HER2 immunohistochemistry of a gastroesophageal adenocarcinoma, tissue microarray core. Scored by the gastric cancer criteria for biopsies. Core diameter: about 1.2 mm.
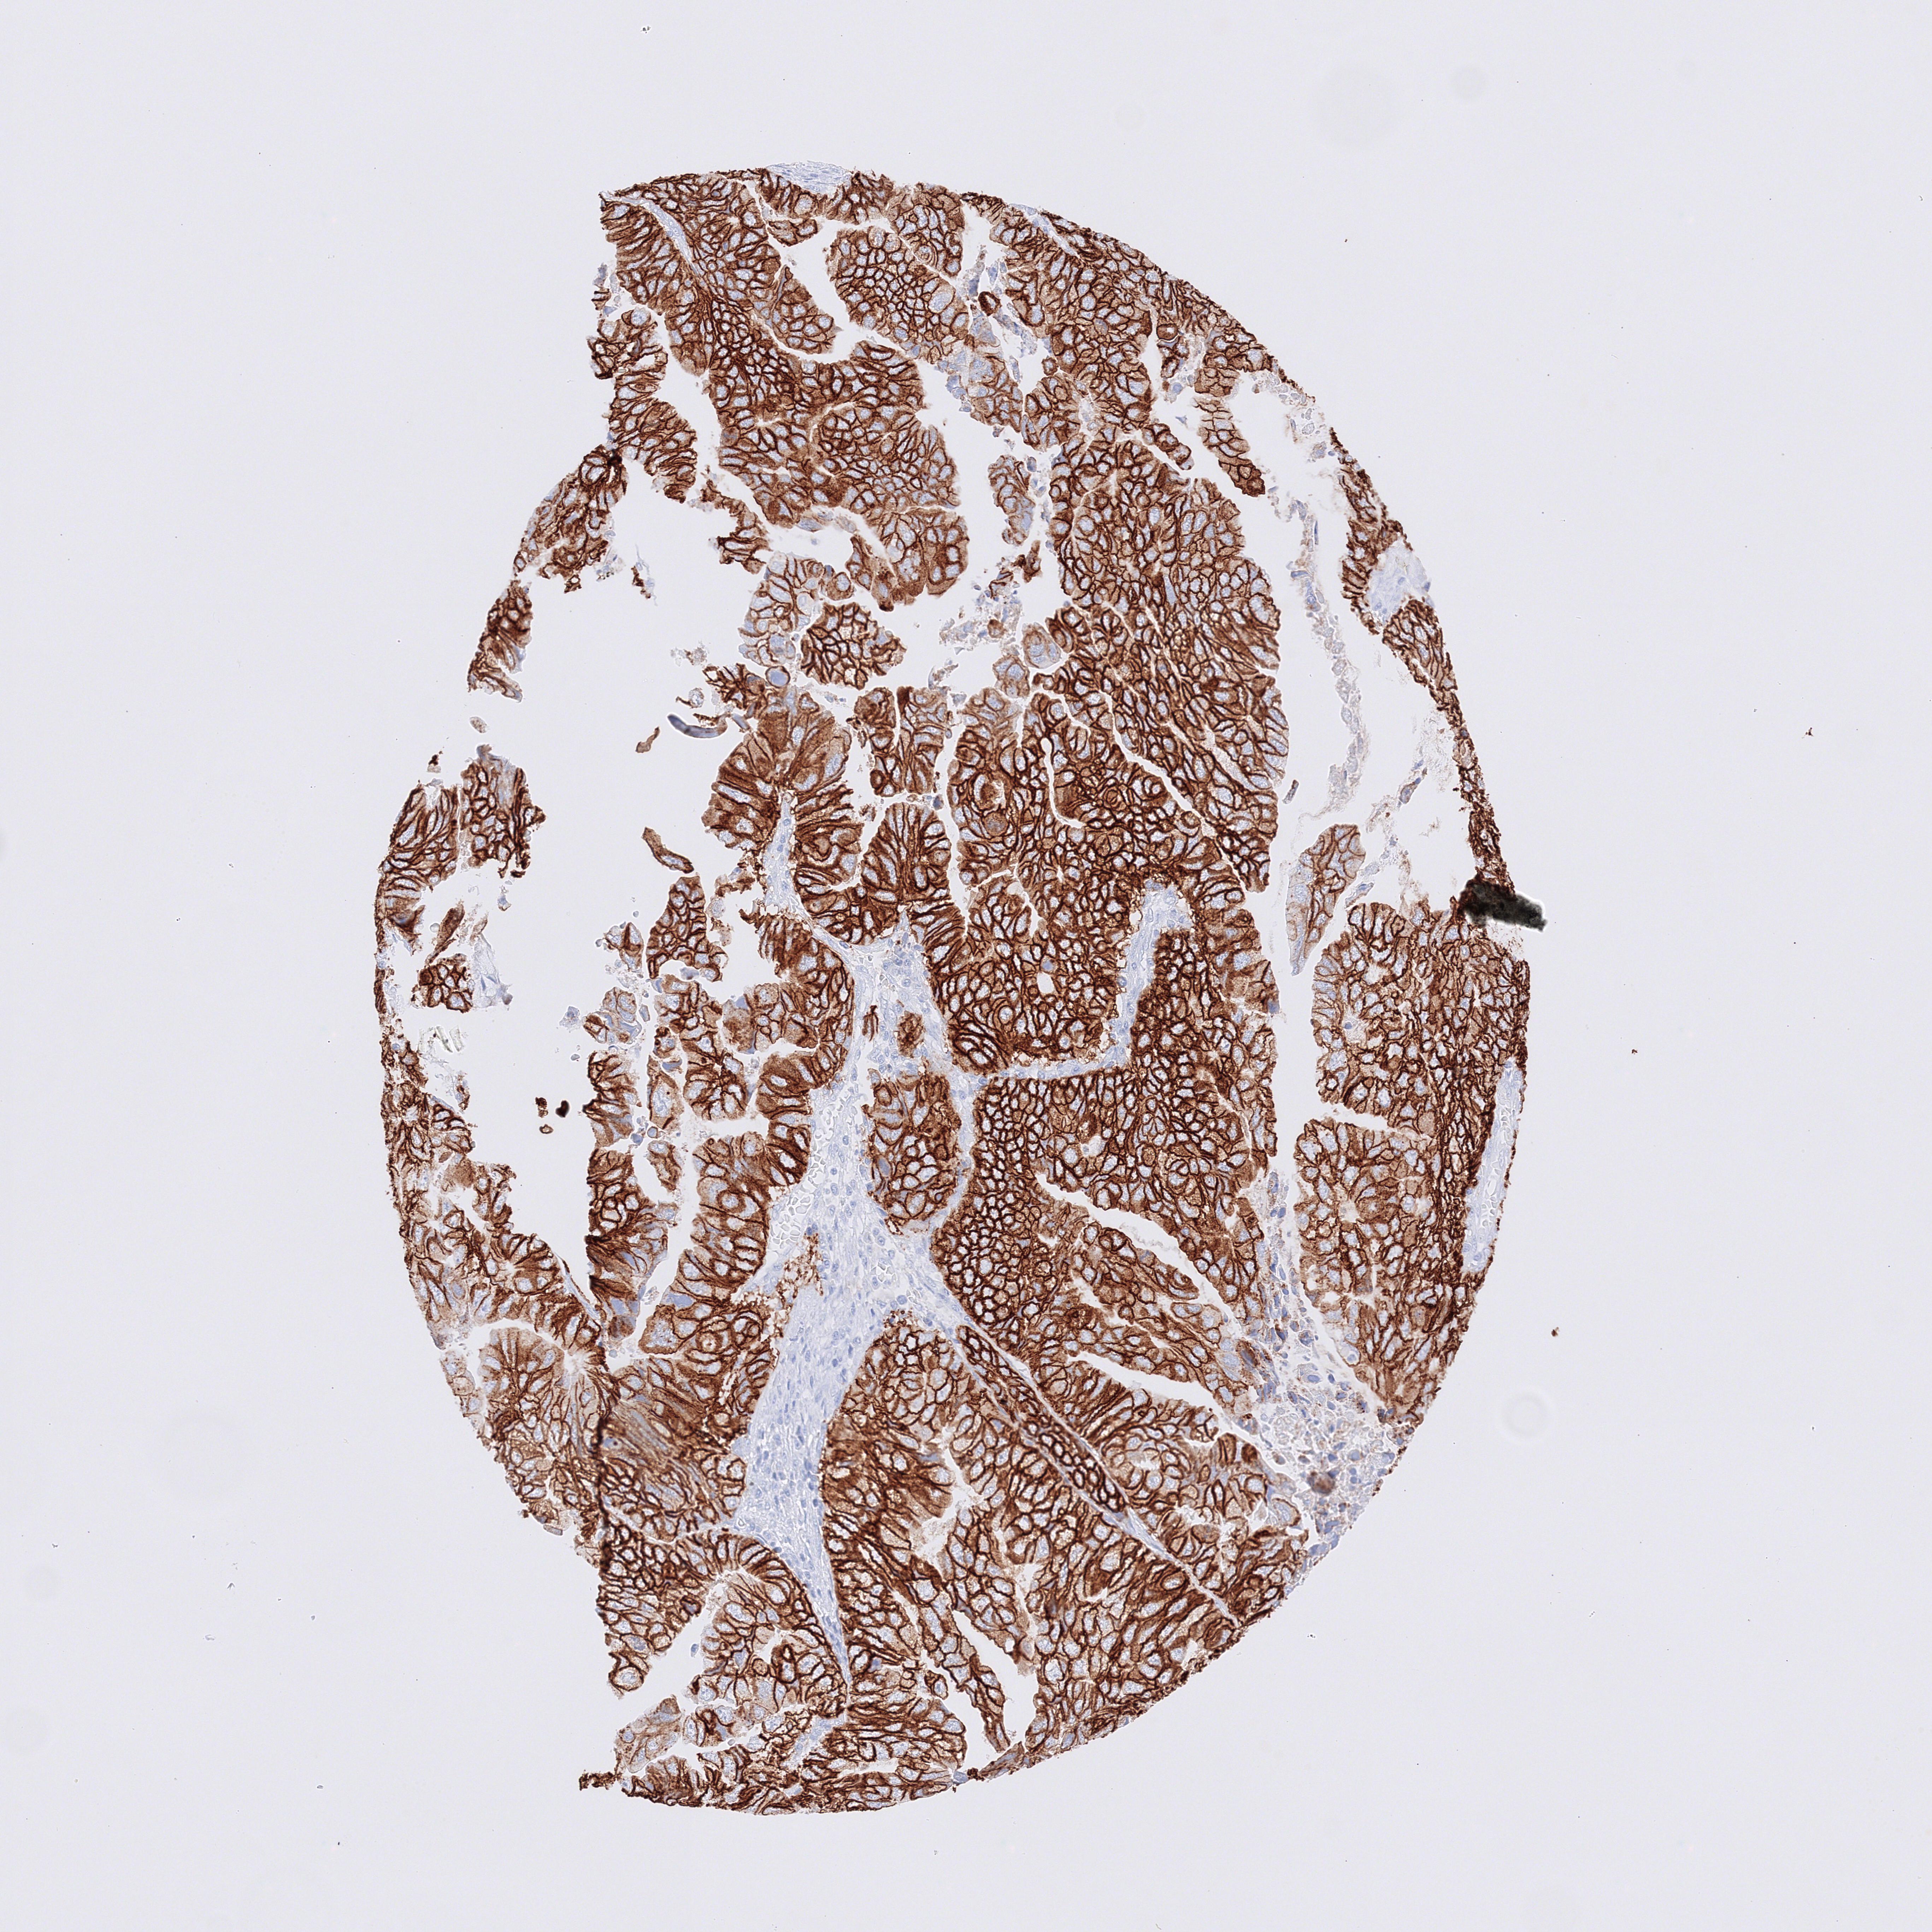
IHC score: 3+, positive. This score means strong complete, basolateral or lateral membrane staining in a group of at least 5 tumor cells.